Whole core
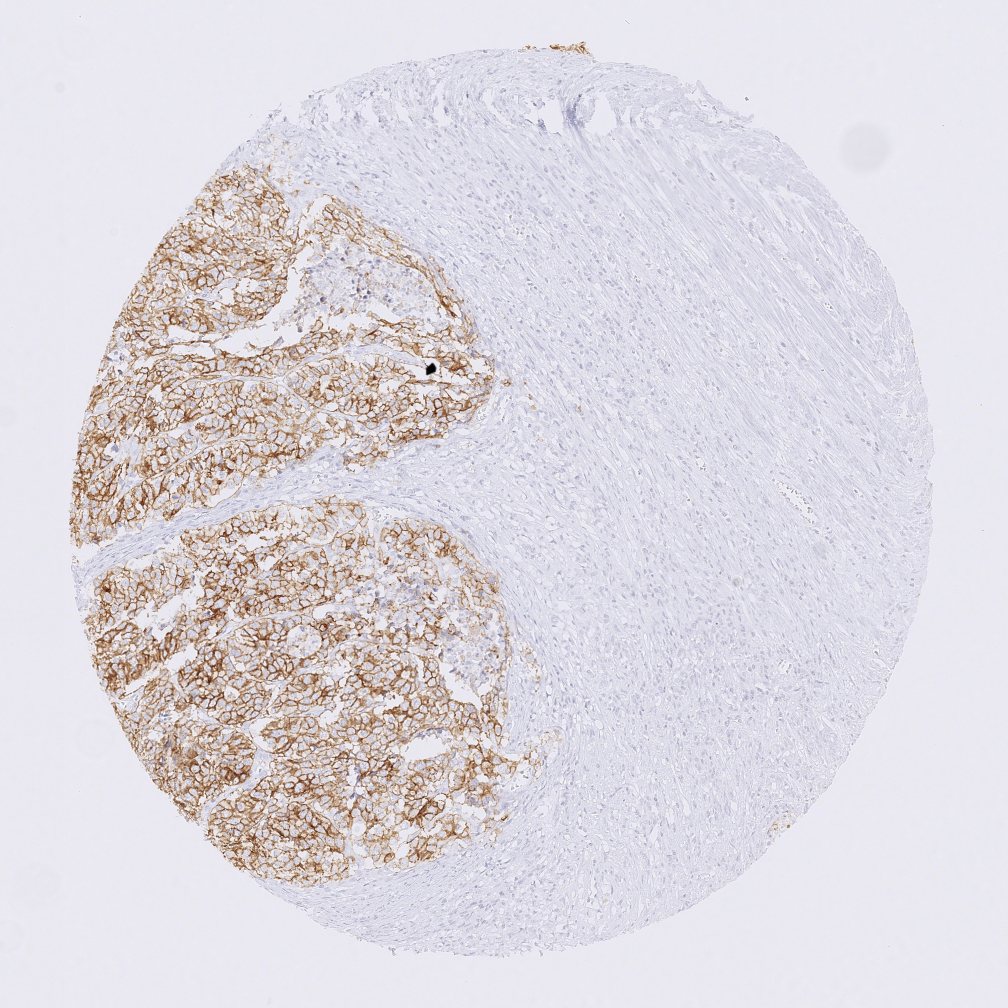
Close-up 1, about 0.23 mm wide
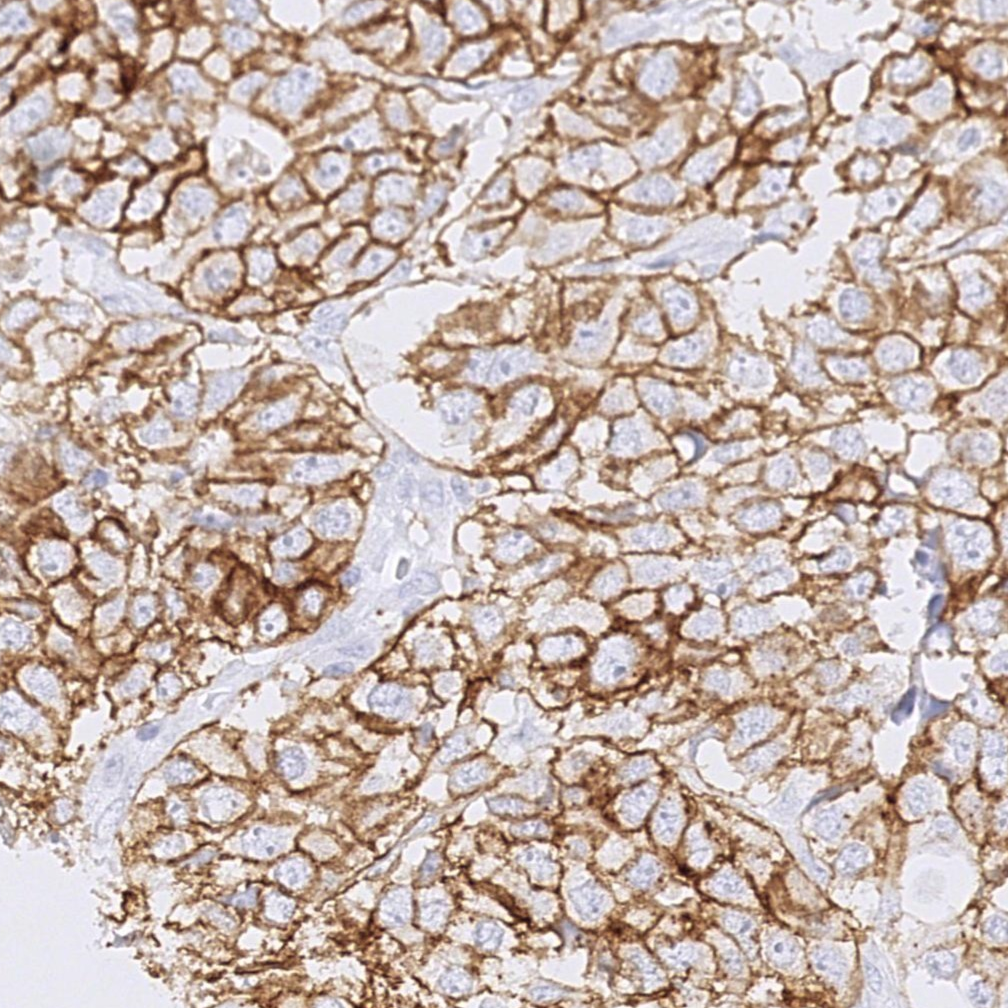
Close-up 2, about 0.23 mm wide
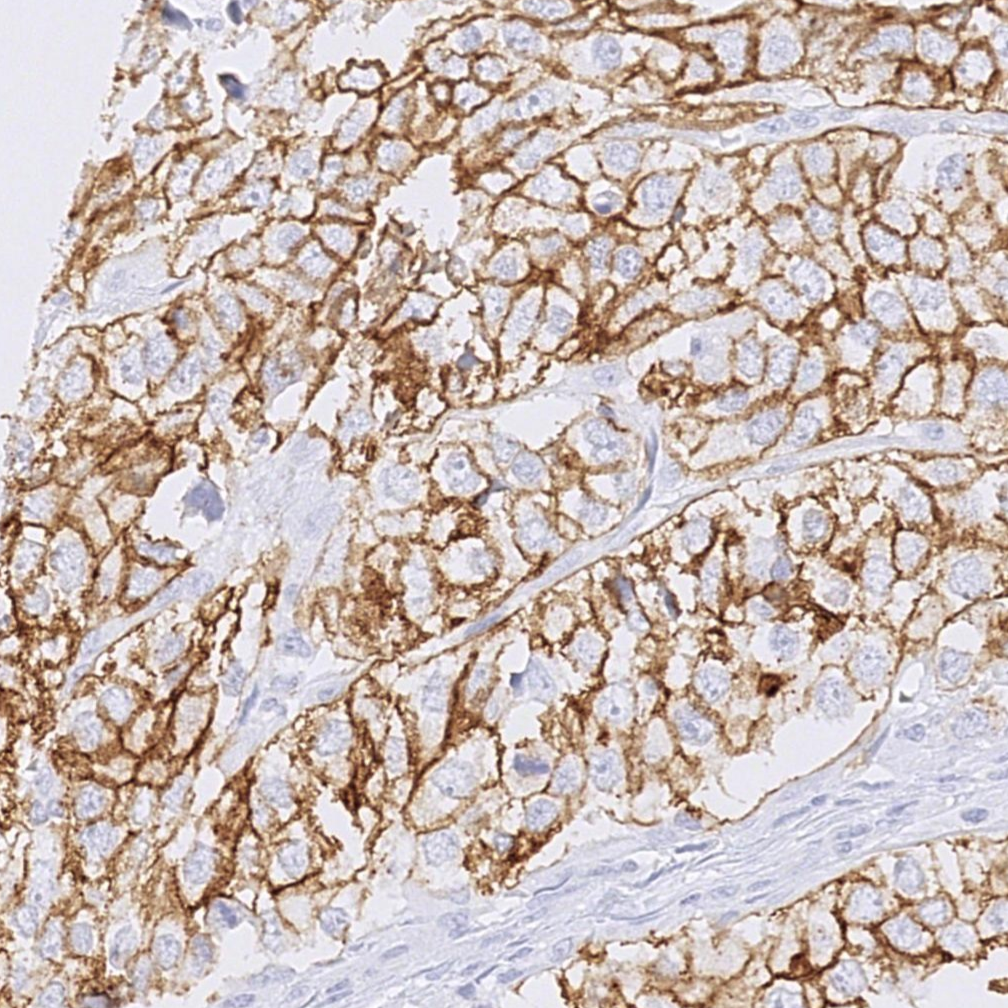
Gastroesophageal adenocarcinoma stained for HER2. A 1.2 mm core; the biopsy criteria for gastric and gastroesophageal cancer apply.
{"her2_ihc_score": "3+", "interpretation": "positive"}